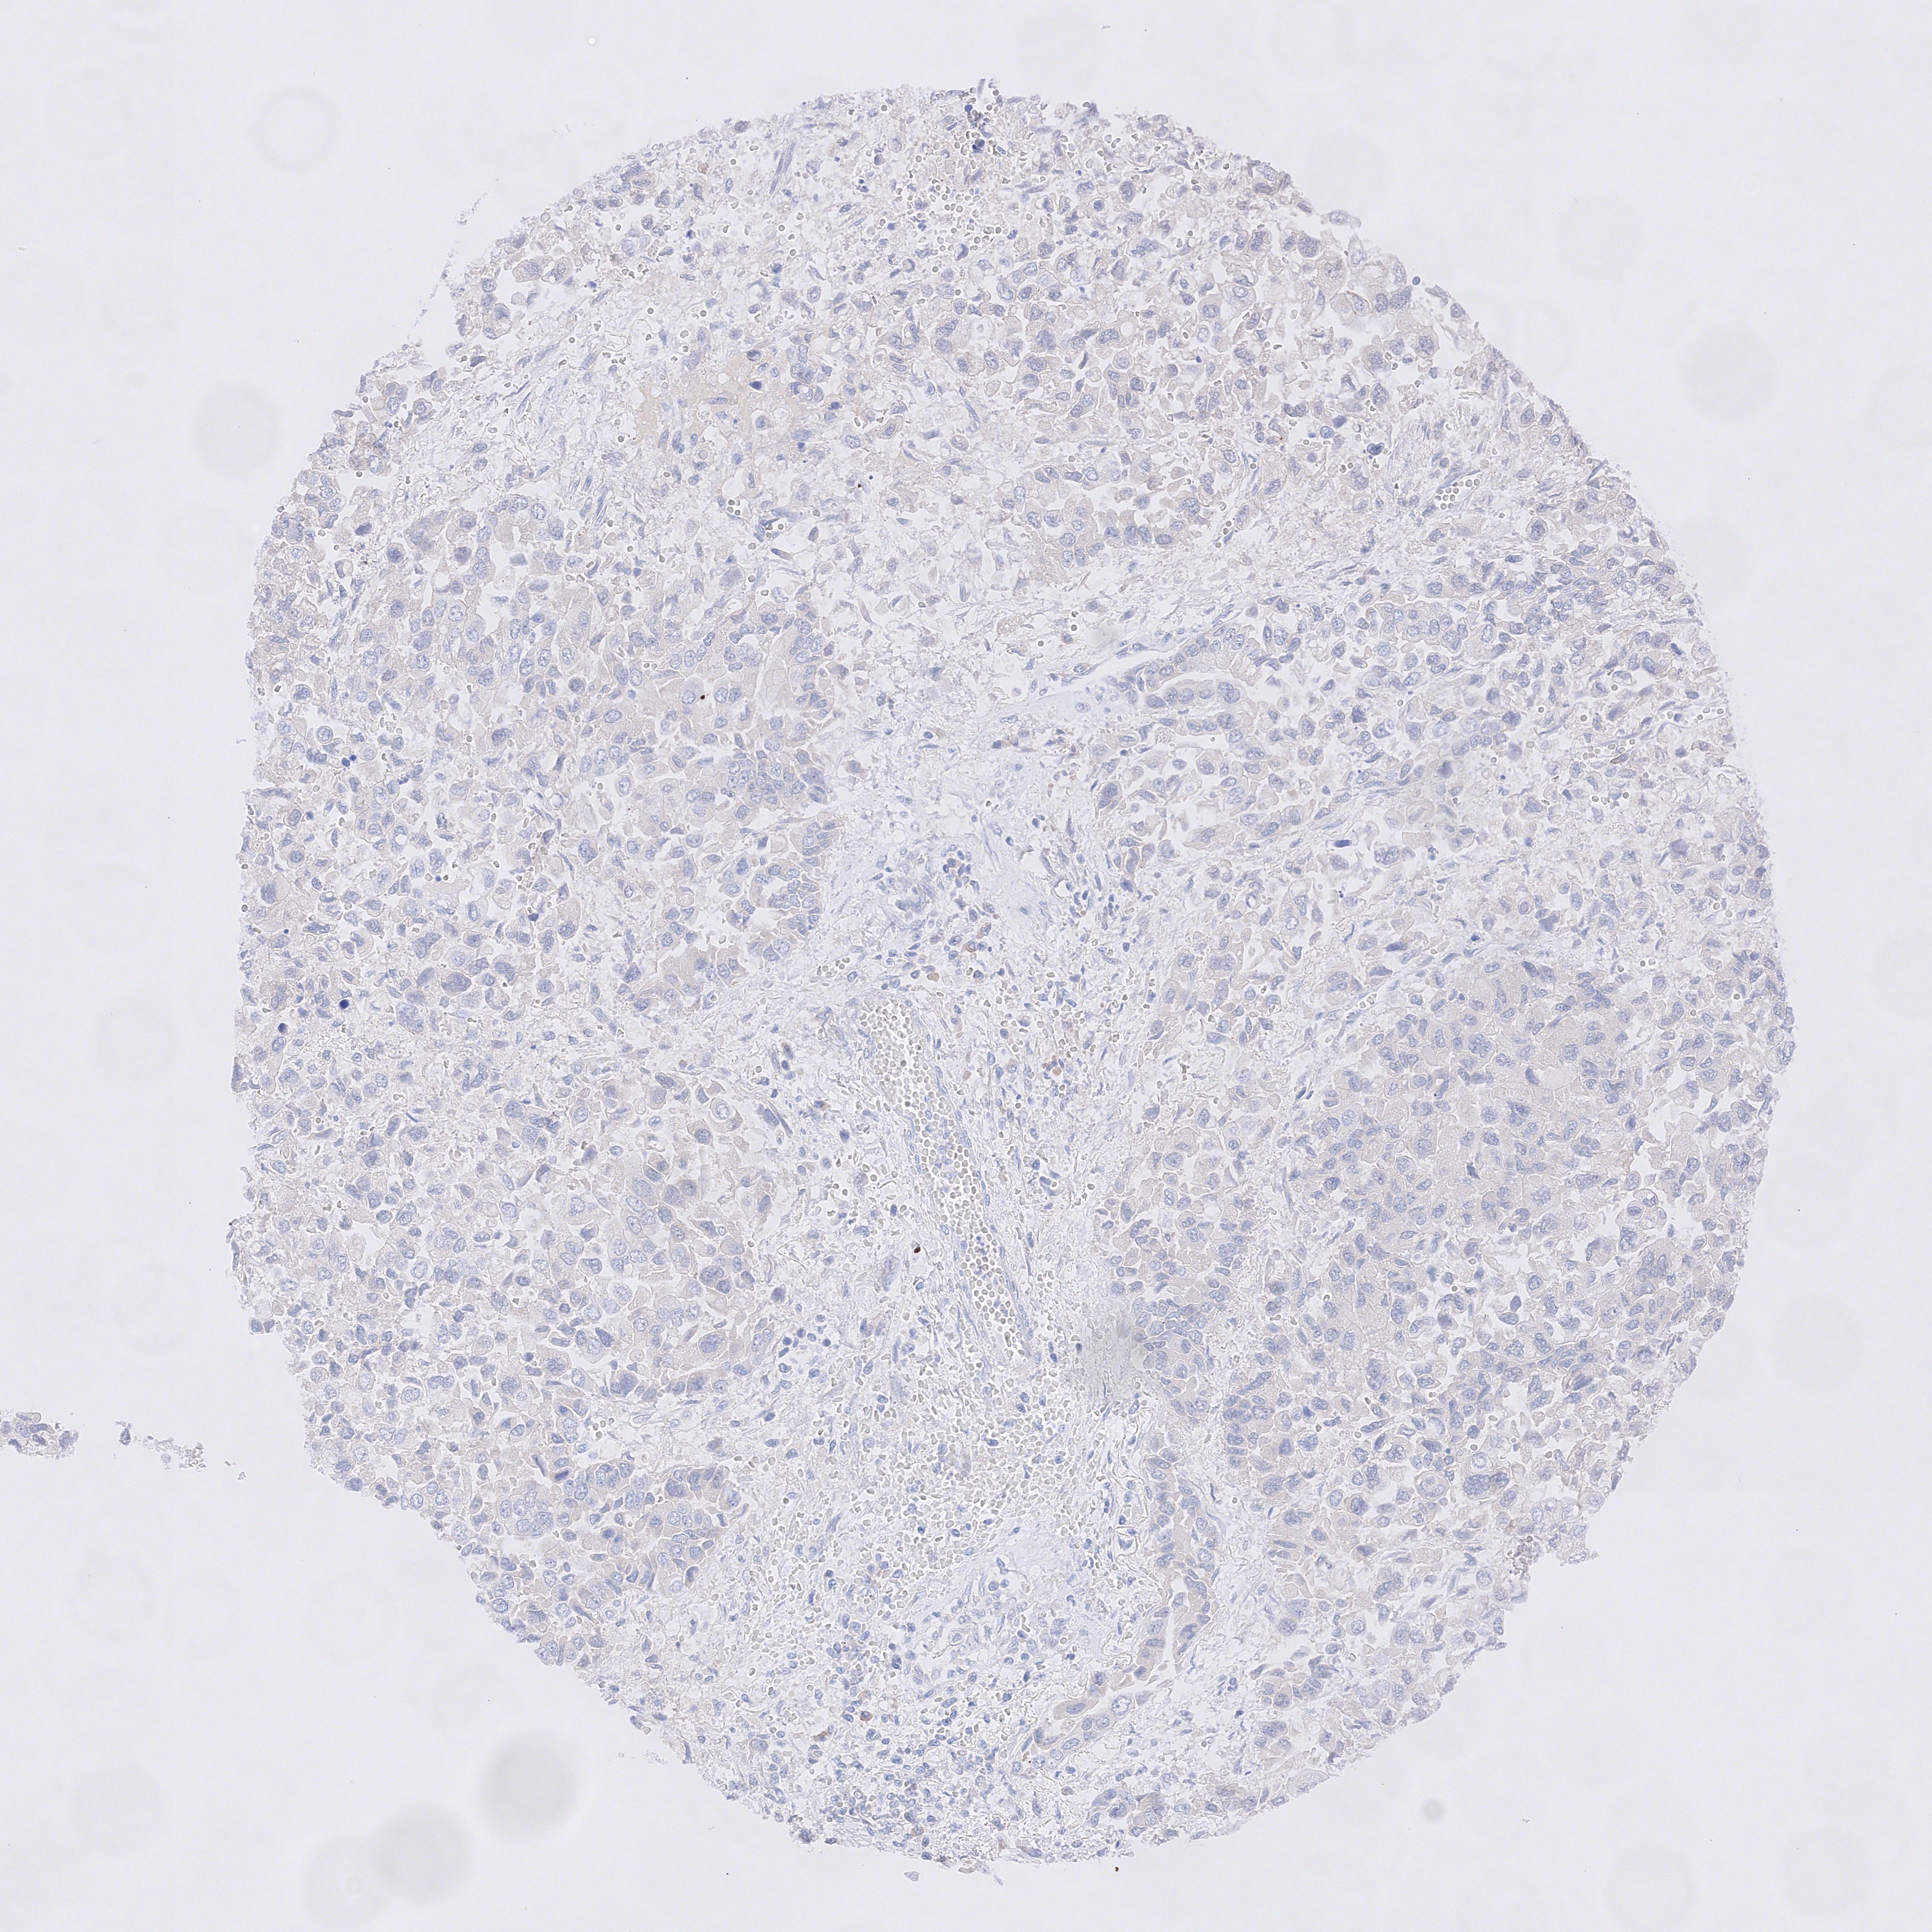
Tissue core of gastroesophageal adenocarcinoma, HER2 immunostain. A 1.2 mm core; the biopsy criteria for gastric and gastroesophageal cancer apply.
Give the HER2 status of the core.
This core's HER2 status is negative.